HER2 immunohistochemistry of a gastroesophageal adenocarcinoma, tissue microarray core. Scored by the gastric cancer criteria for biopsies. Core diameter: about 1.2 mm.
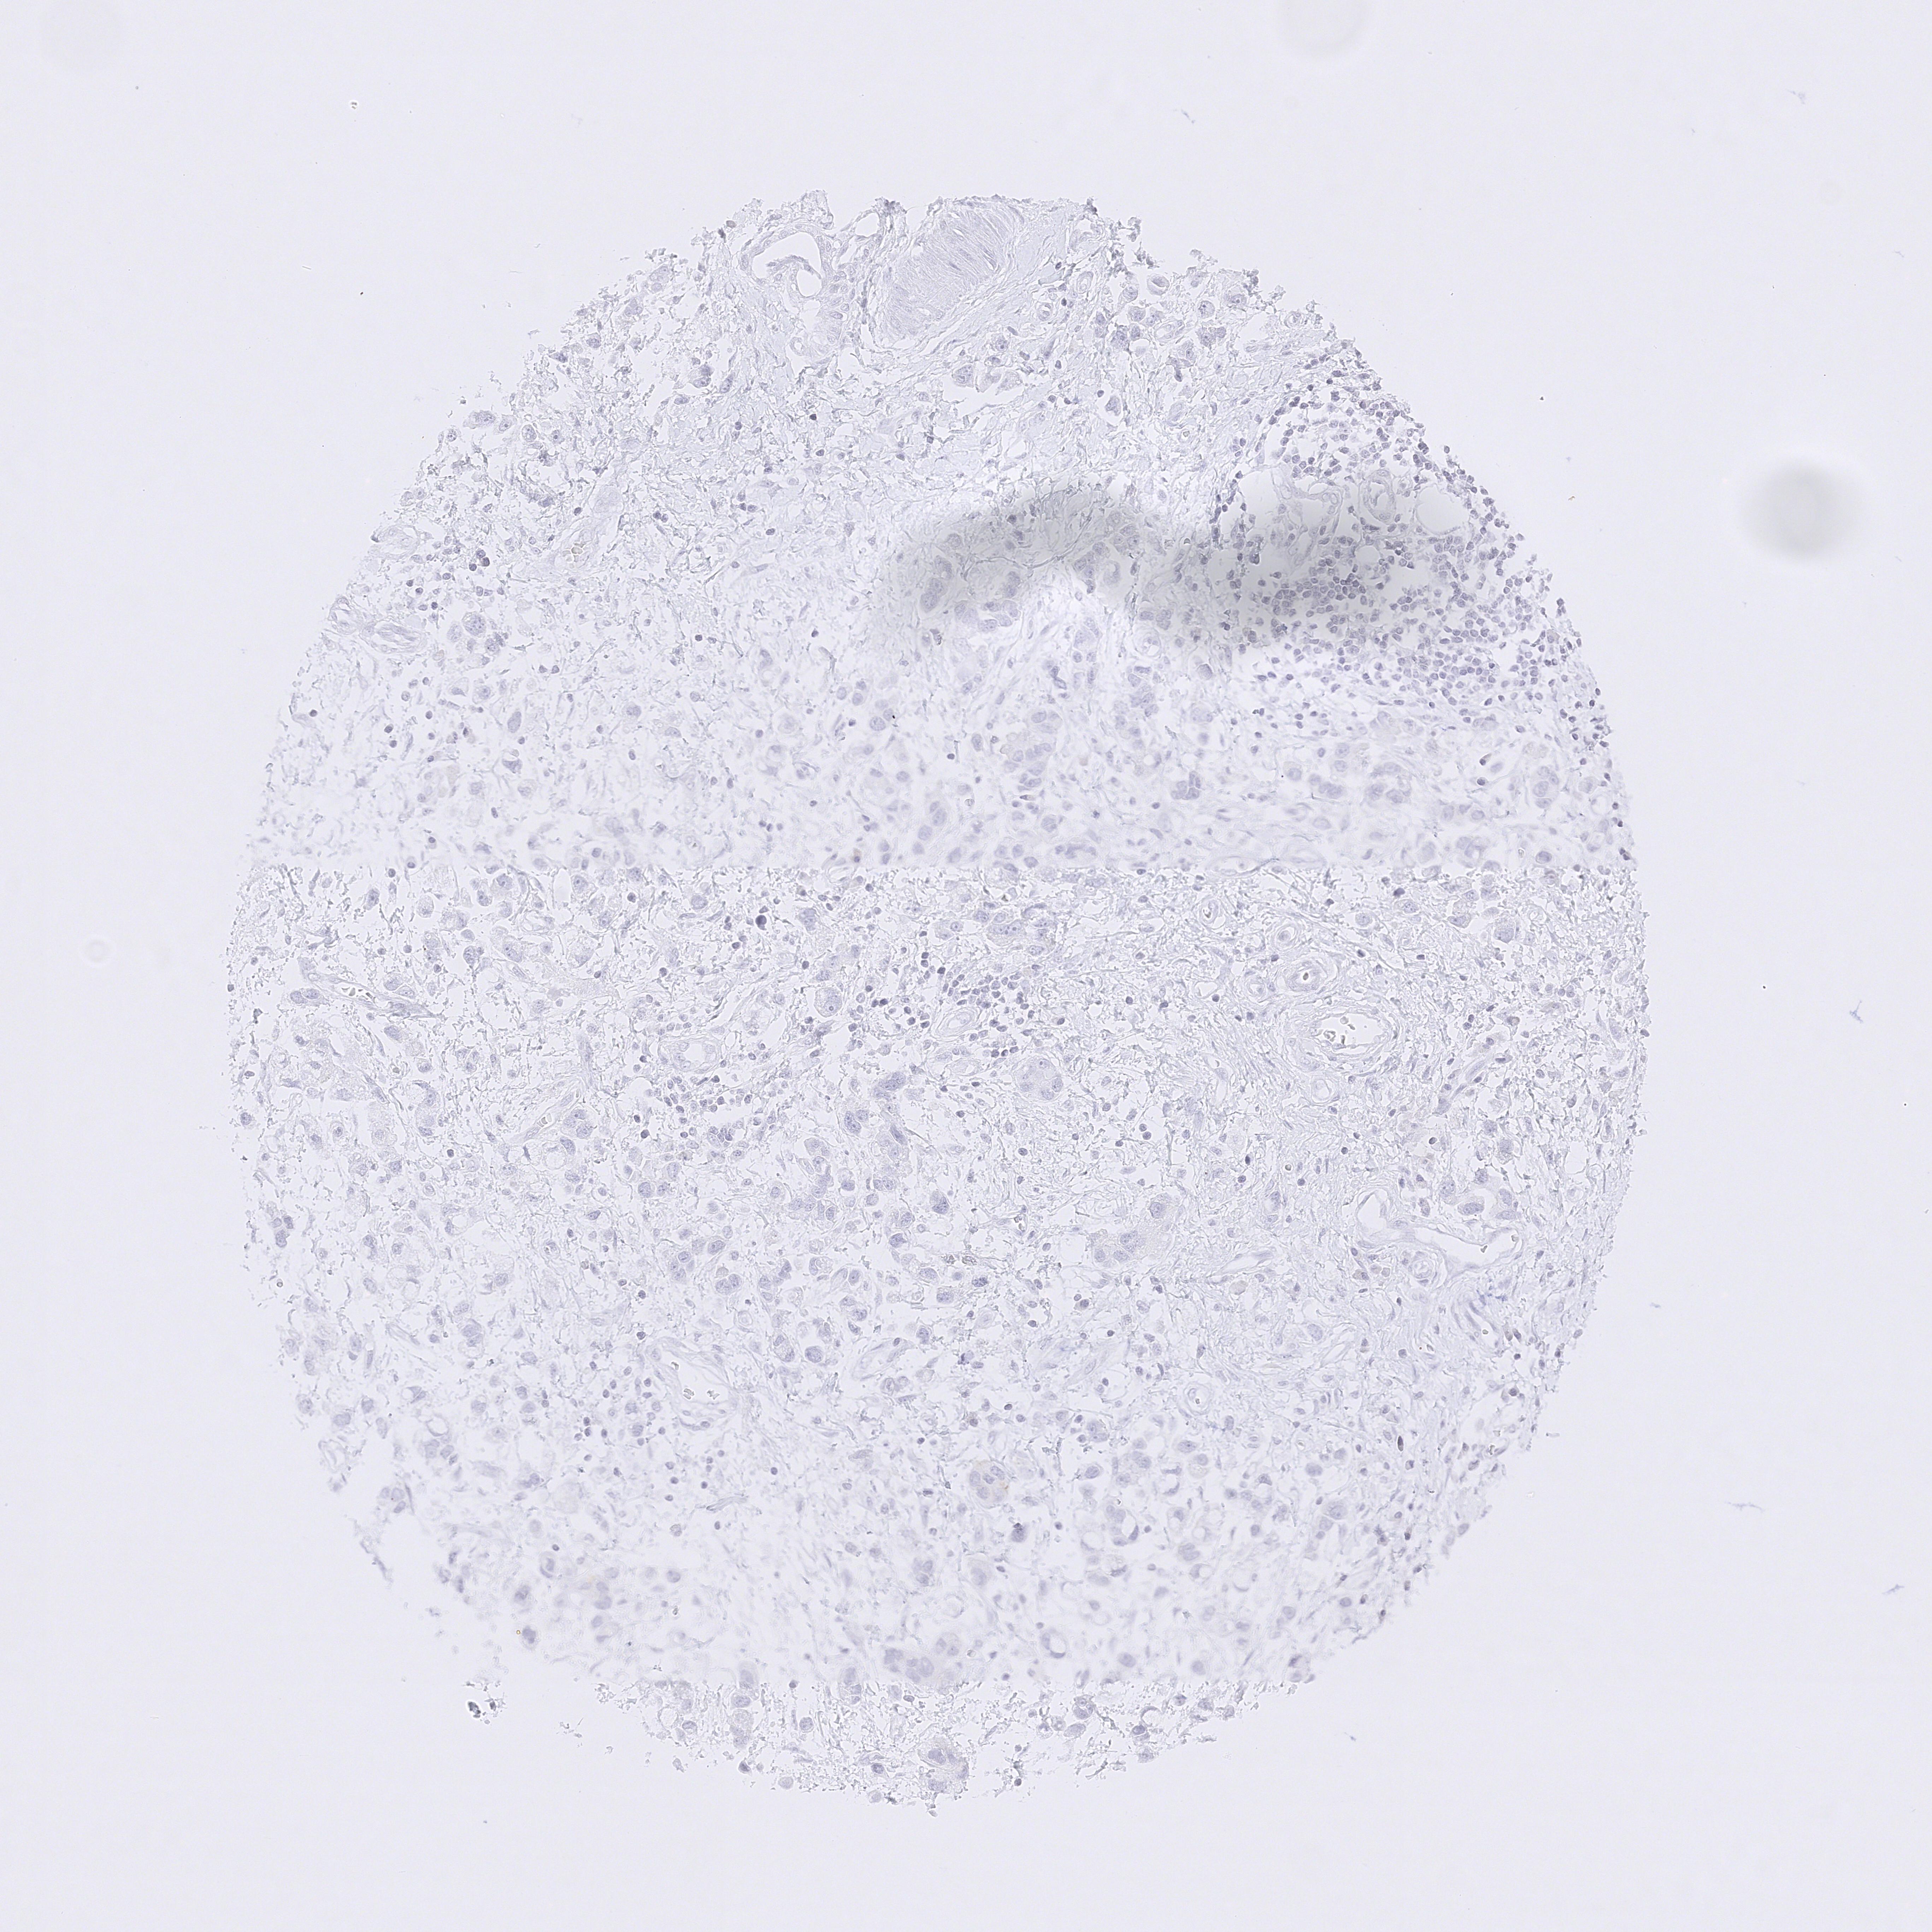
{"her2_ihc_score": "0", "interpretation": "negative"}